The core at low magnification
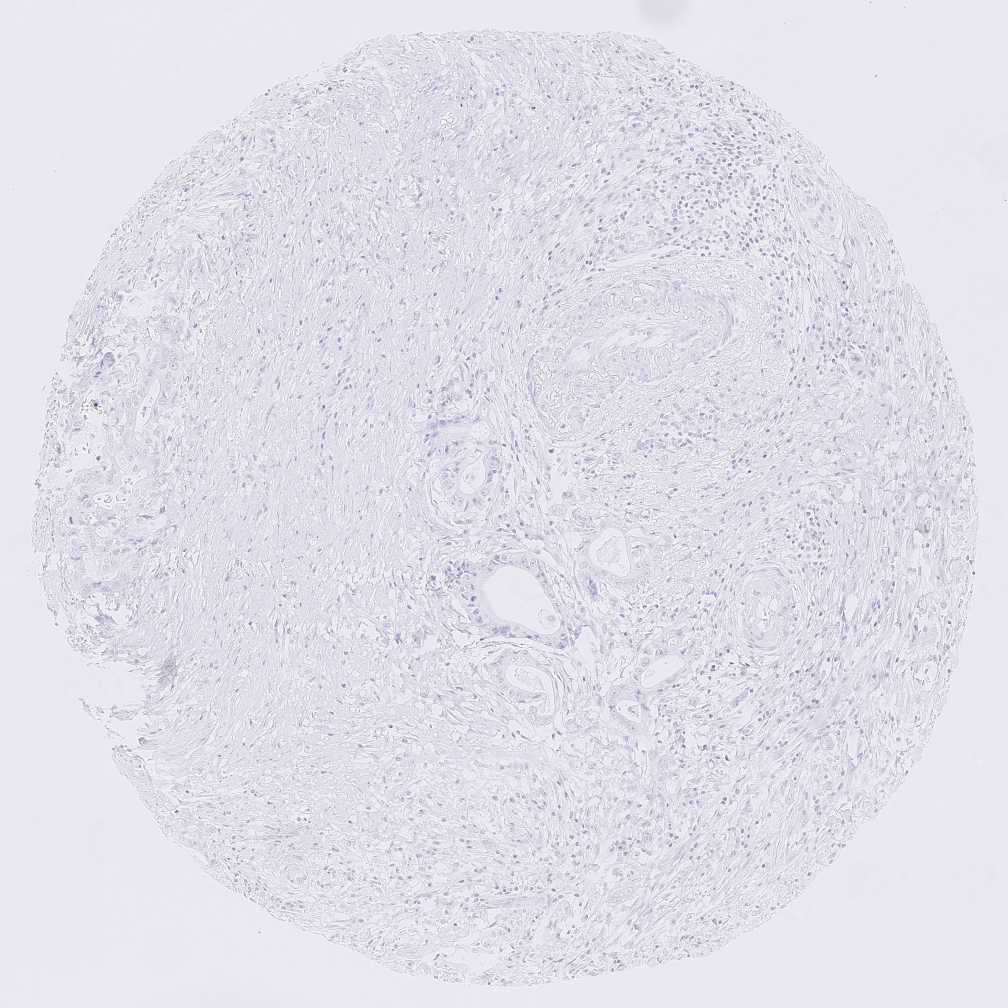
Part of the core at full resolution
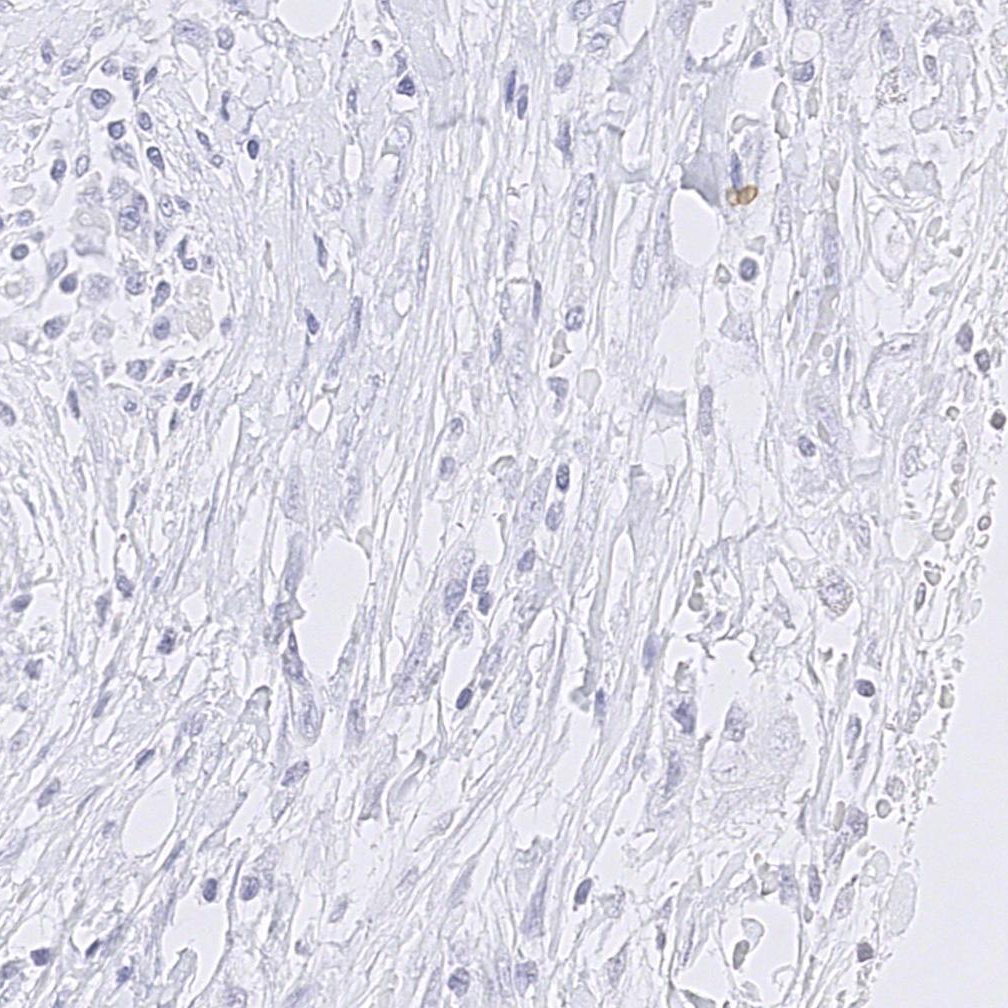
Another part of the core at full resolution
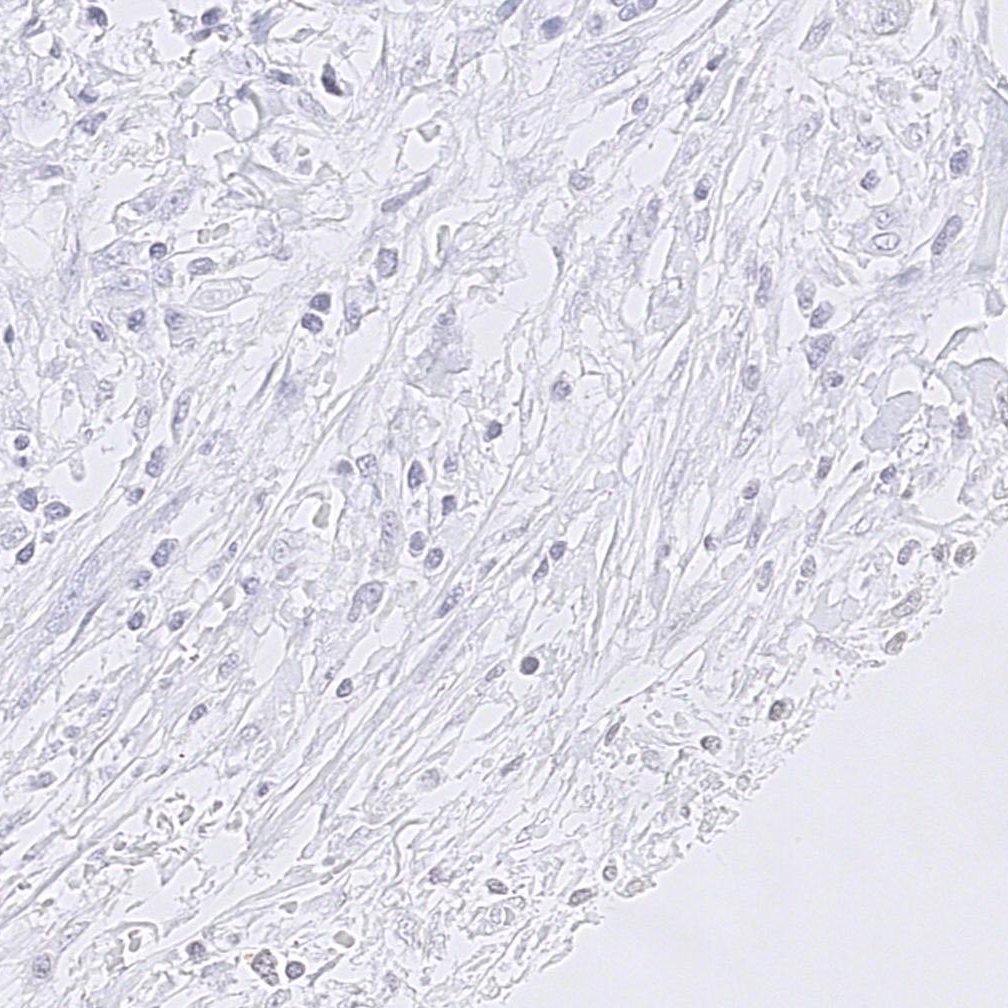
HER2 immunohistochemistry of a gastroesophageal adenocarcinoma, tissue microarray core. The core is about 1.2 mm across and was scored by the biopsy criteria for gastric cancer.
IHC score: 0, negative. This score means no group of 5 or more tumor cells with membrane staining.